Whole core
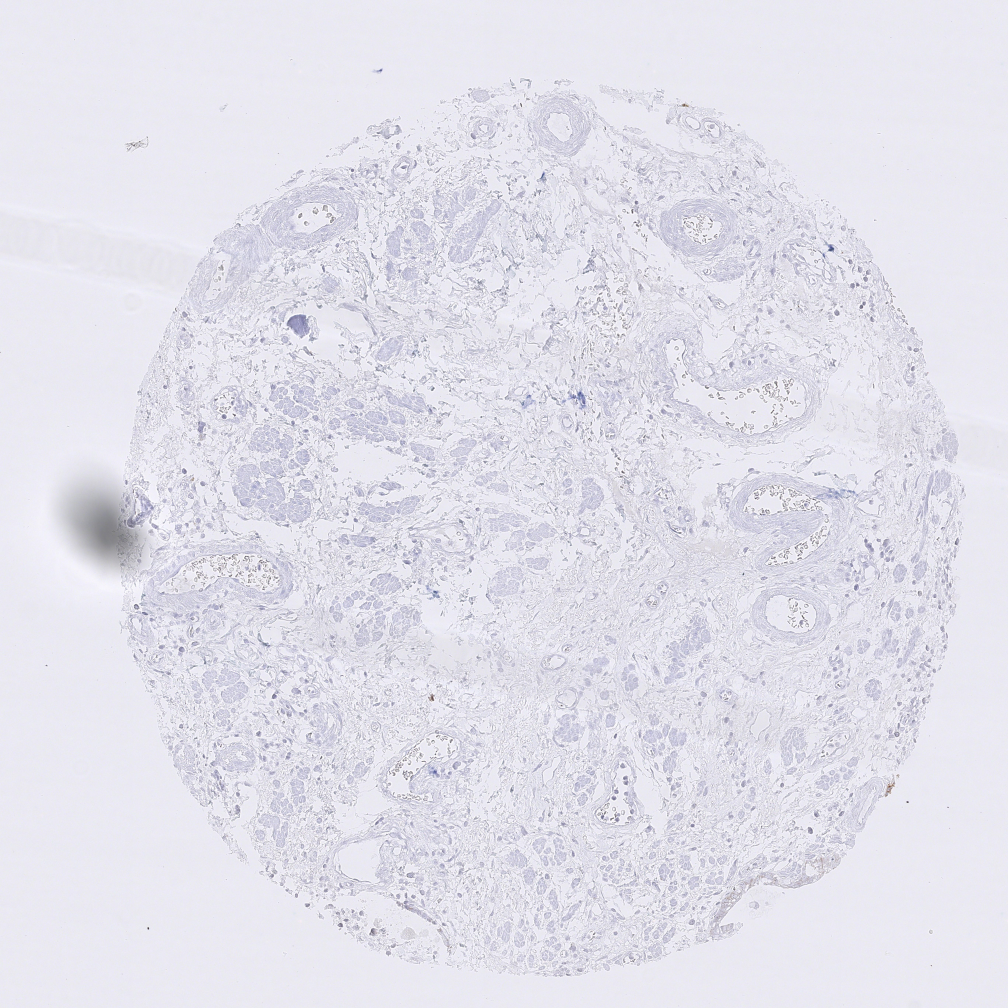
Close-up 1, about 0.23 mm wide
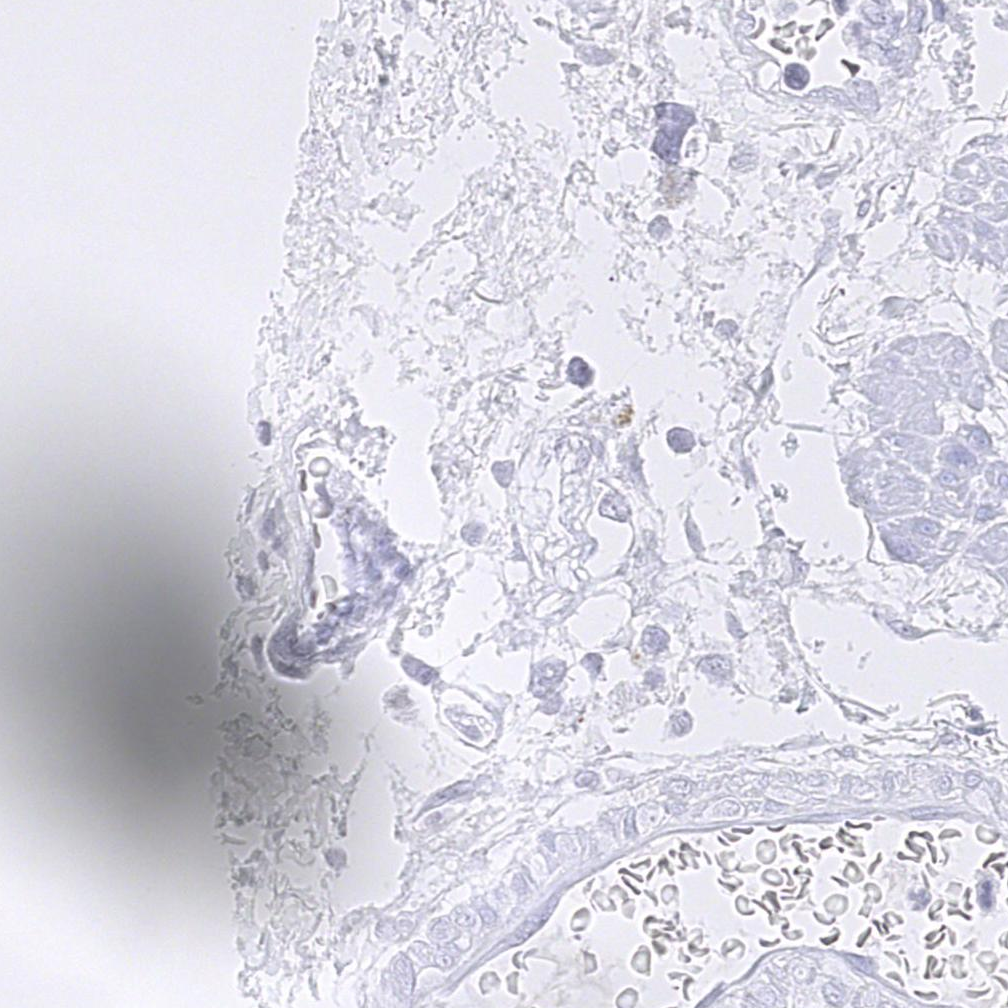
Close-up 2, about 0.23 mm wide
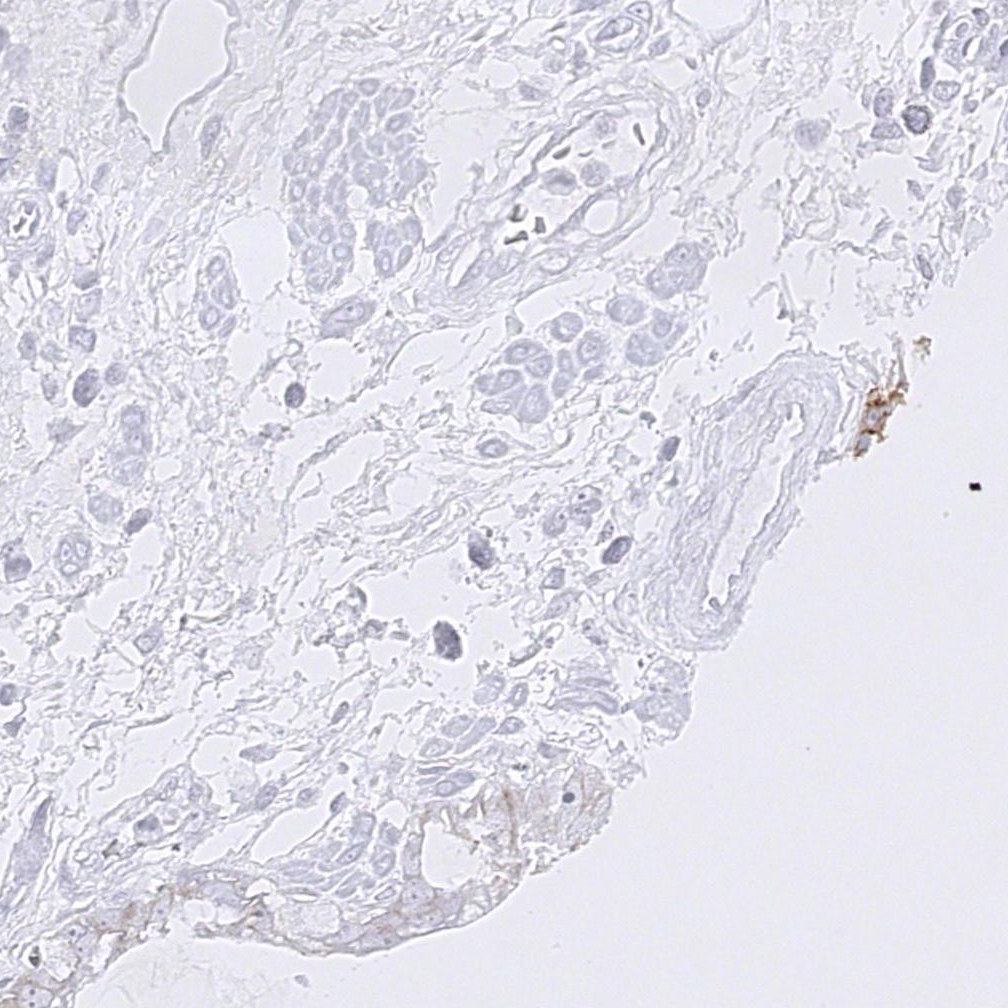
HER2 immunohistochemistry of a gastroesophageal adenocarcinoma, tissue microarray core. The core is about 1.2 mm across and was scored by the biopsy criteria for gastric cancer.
HER2 score 0, defined as no group of 5 or more tumor cells with membrane staining. The result is negative.